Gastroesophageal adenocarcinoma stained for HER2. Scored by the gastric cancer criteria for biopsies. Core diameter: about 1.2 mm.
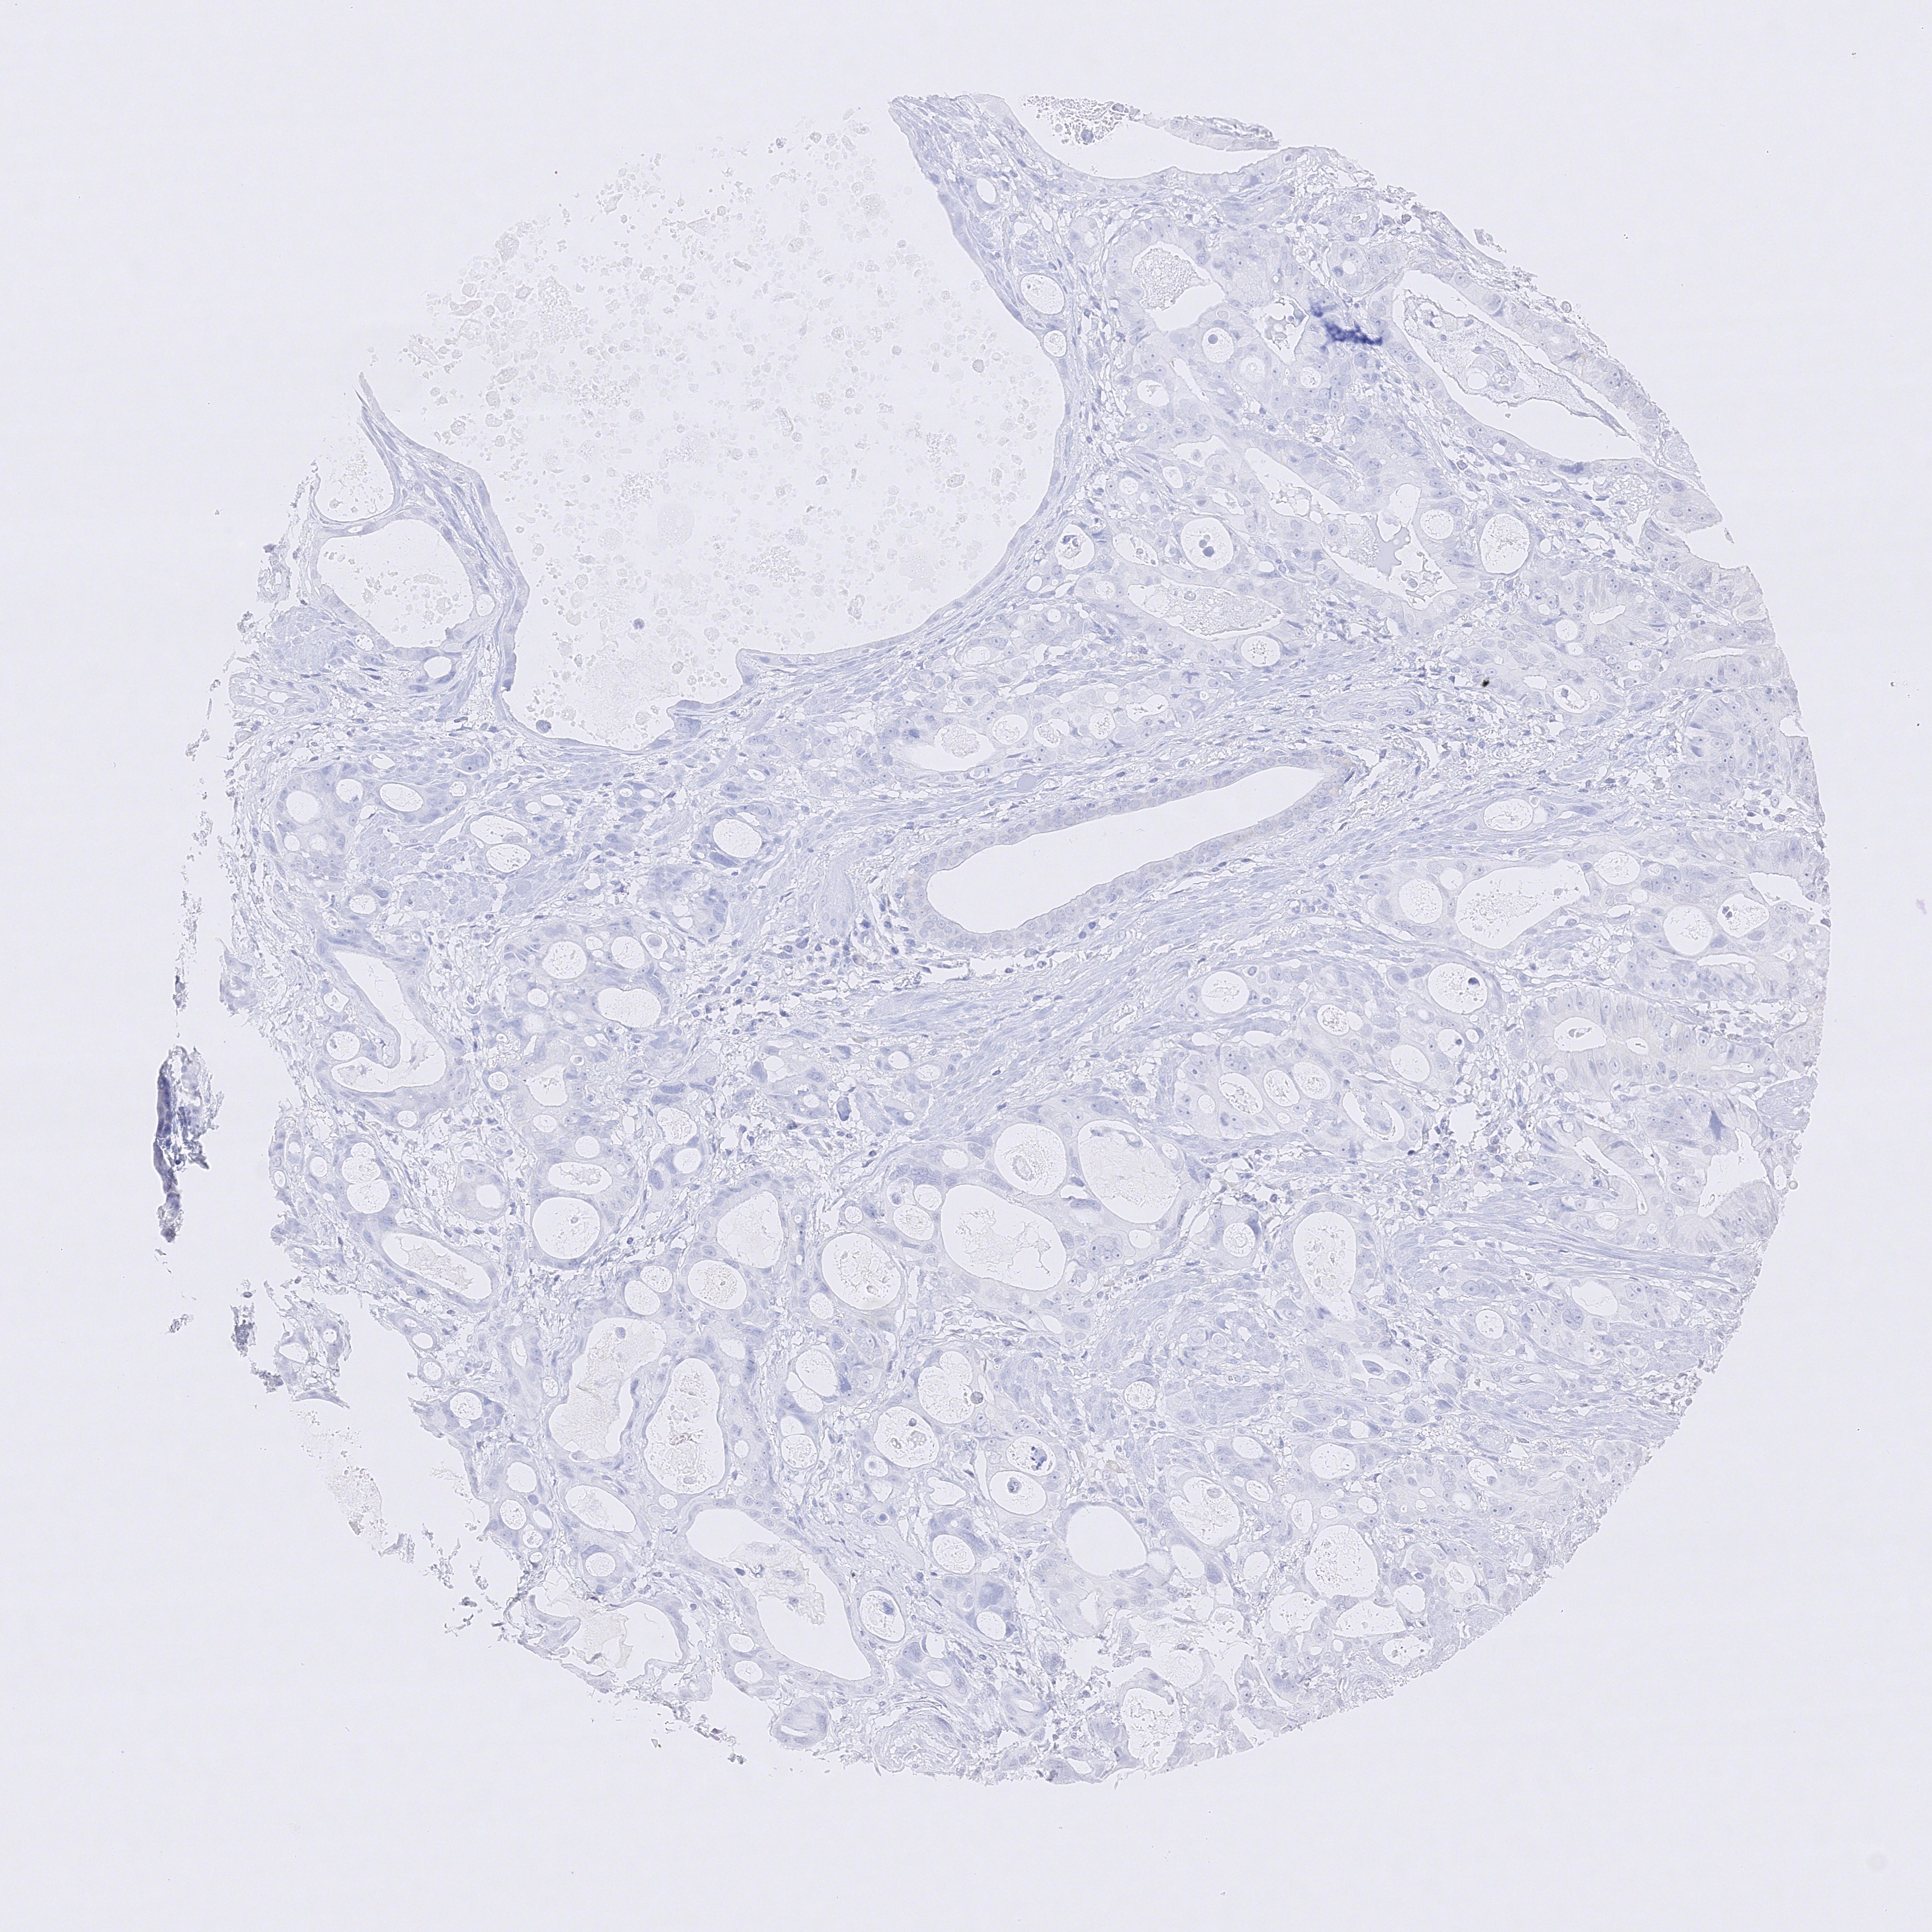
{"her2_score": "0", "interpretation": "negative"}